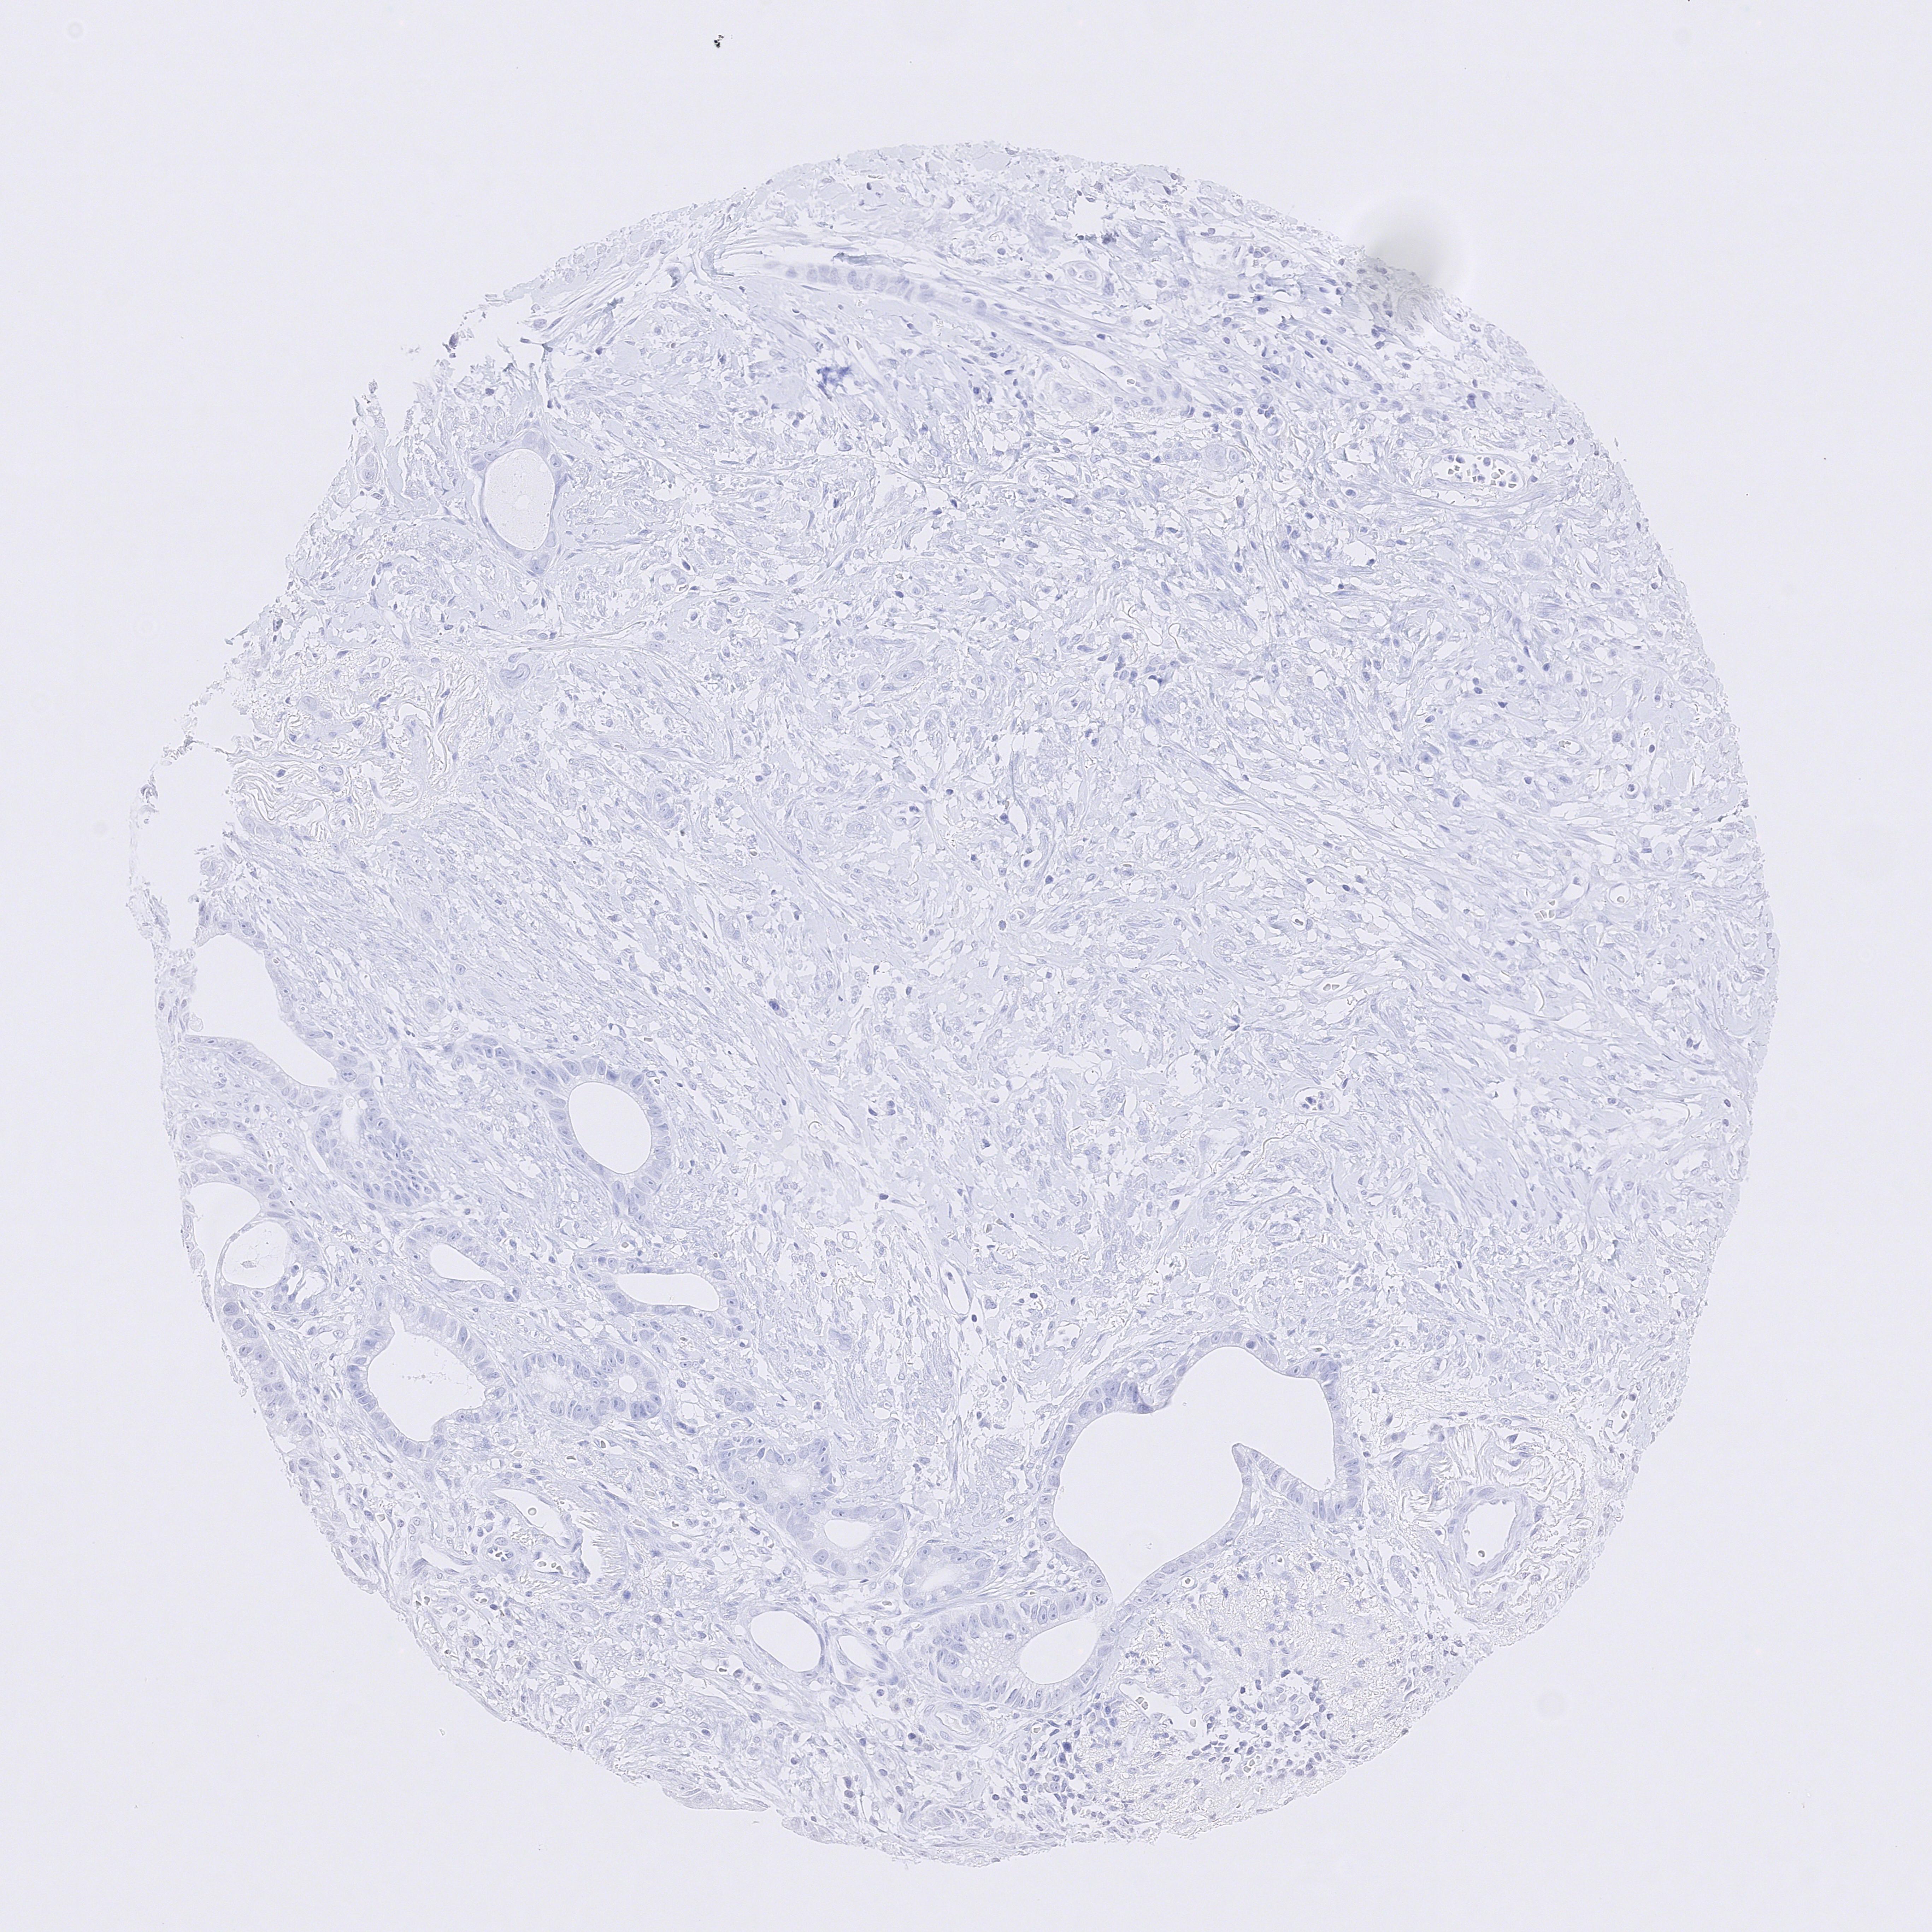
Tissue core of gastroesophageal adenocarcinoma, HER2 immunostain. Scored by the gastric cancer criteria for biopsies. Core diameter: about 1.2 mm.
Negative for HER2 by immunohistochemistry (score 0).